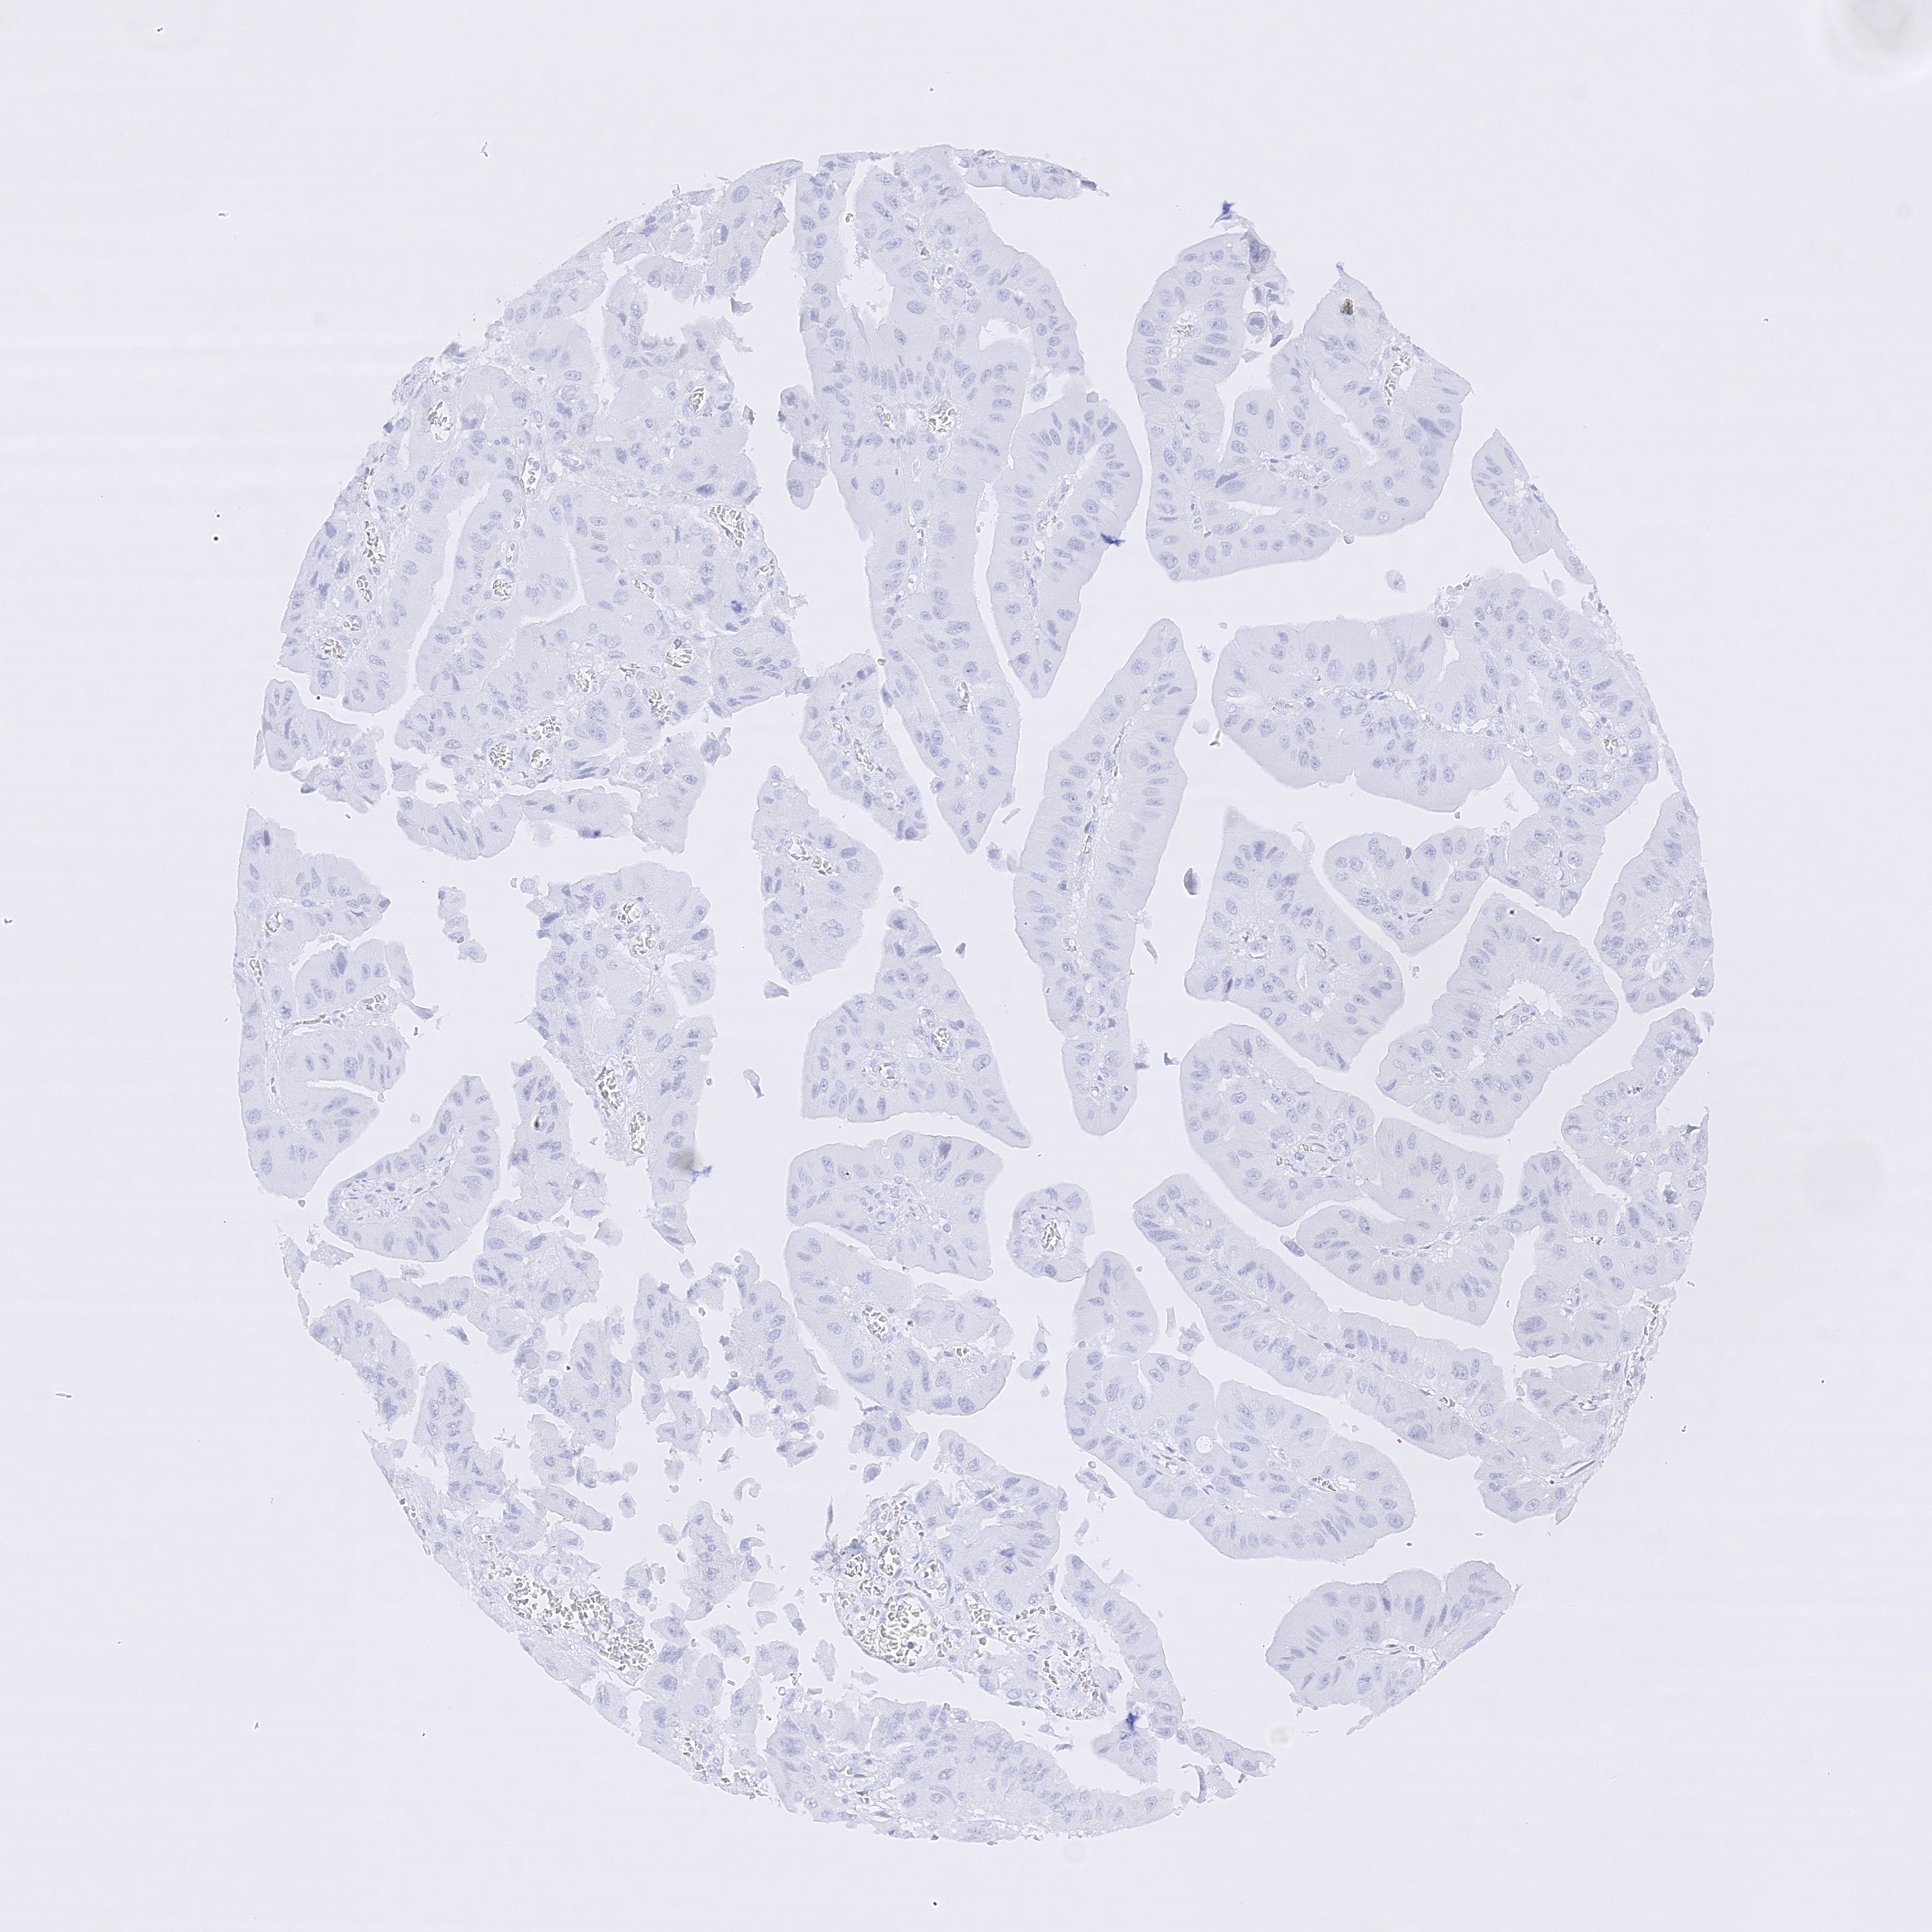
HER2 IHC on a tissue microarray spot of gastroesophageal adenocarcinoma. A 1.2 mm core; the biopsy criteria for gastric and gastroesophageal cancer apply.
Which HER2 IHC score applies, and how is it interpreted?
IHC score 0, defined as no membrane staining, or staining in fewer than 5 tumor cells. The result is negative.